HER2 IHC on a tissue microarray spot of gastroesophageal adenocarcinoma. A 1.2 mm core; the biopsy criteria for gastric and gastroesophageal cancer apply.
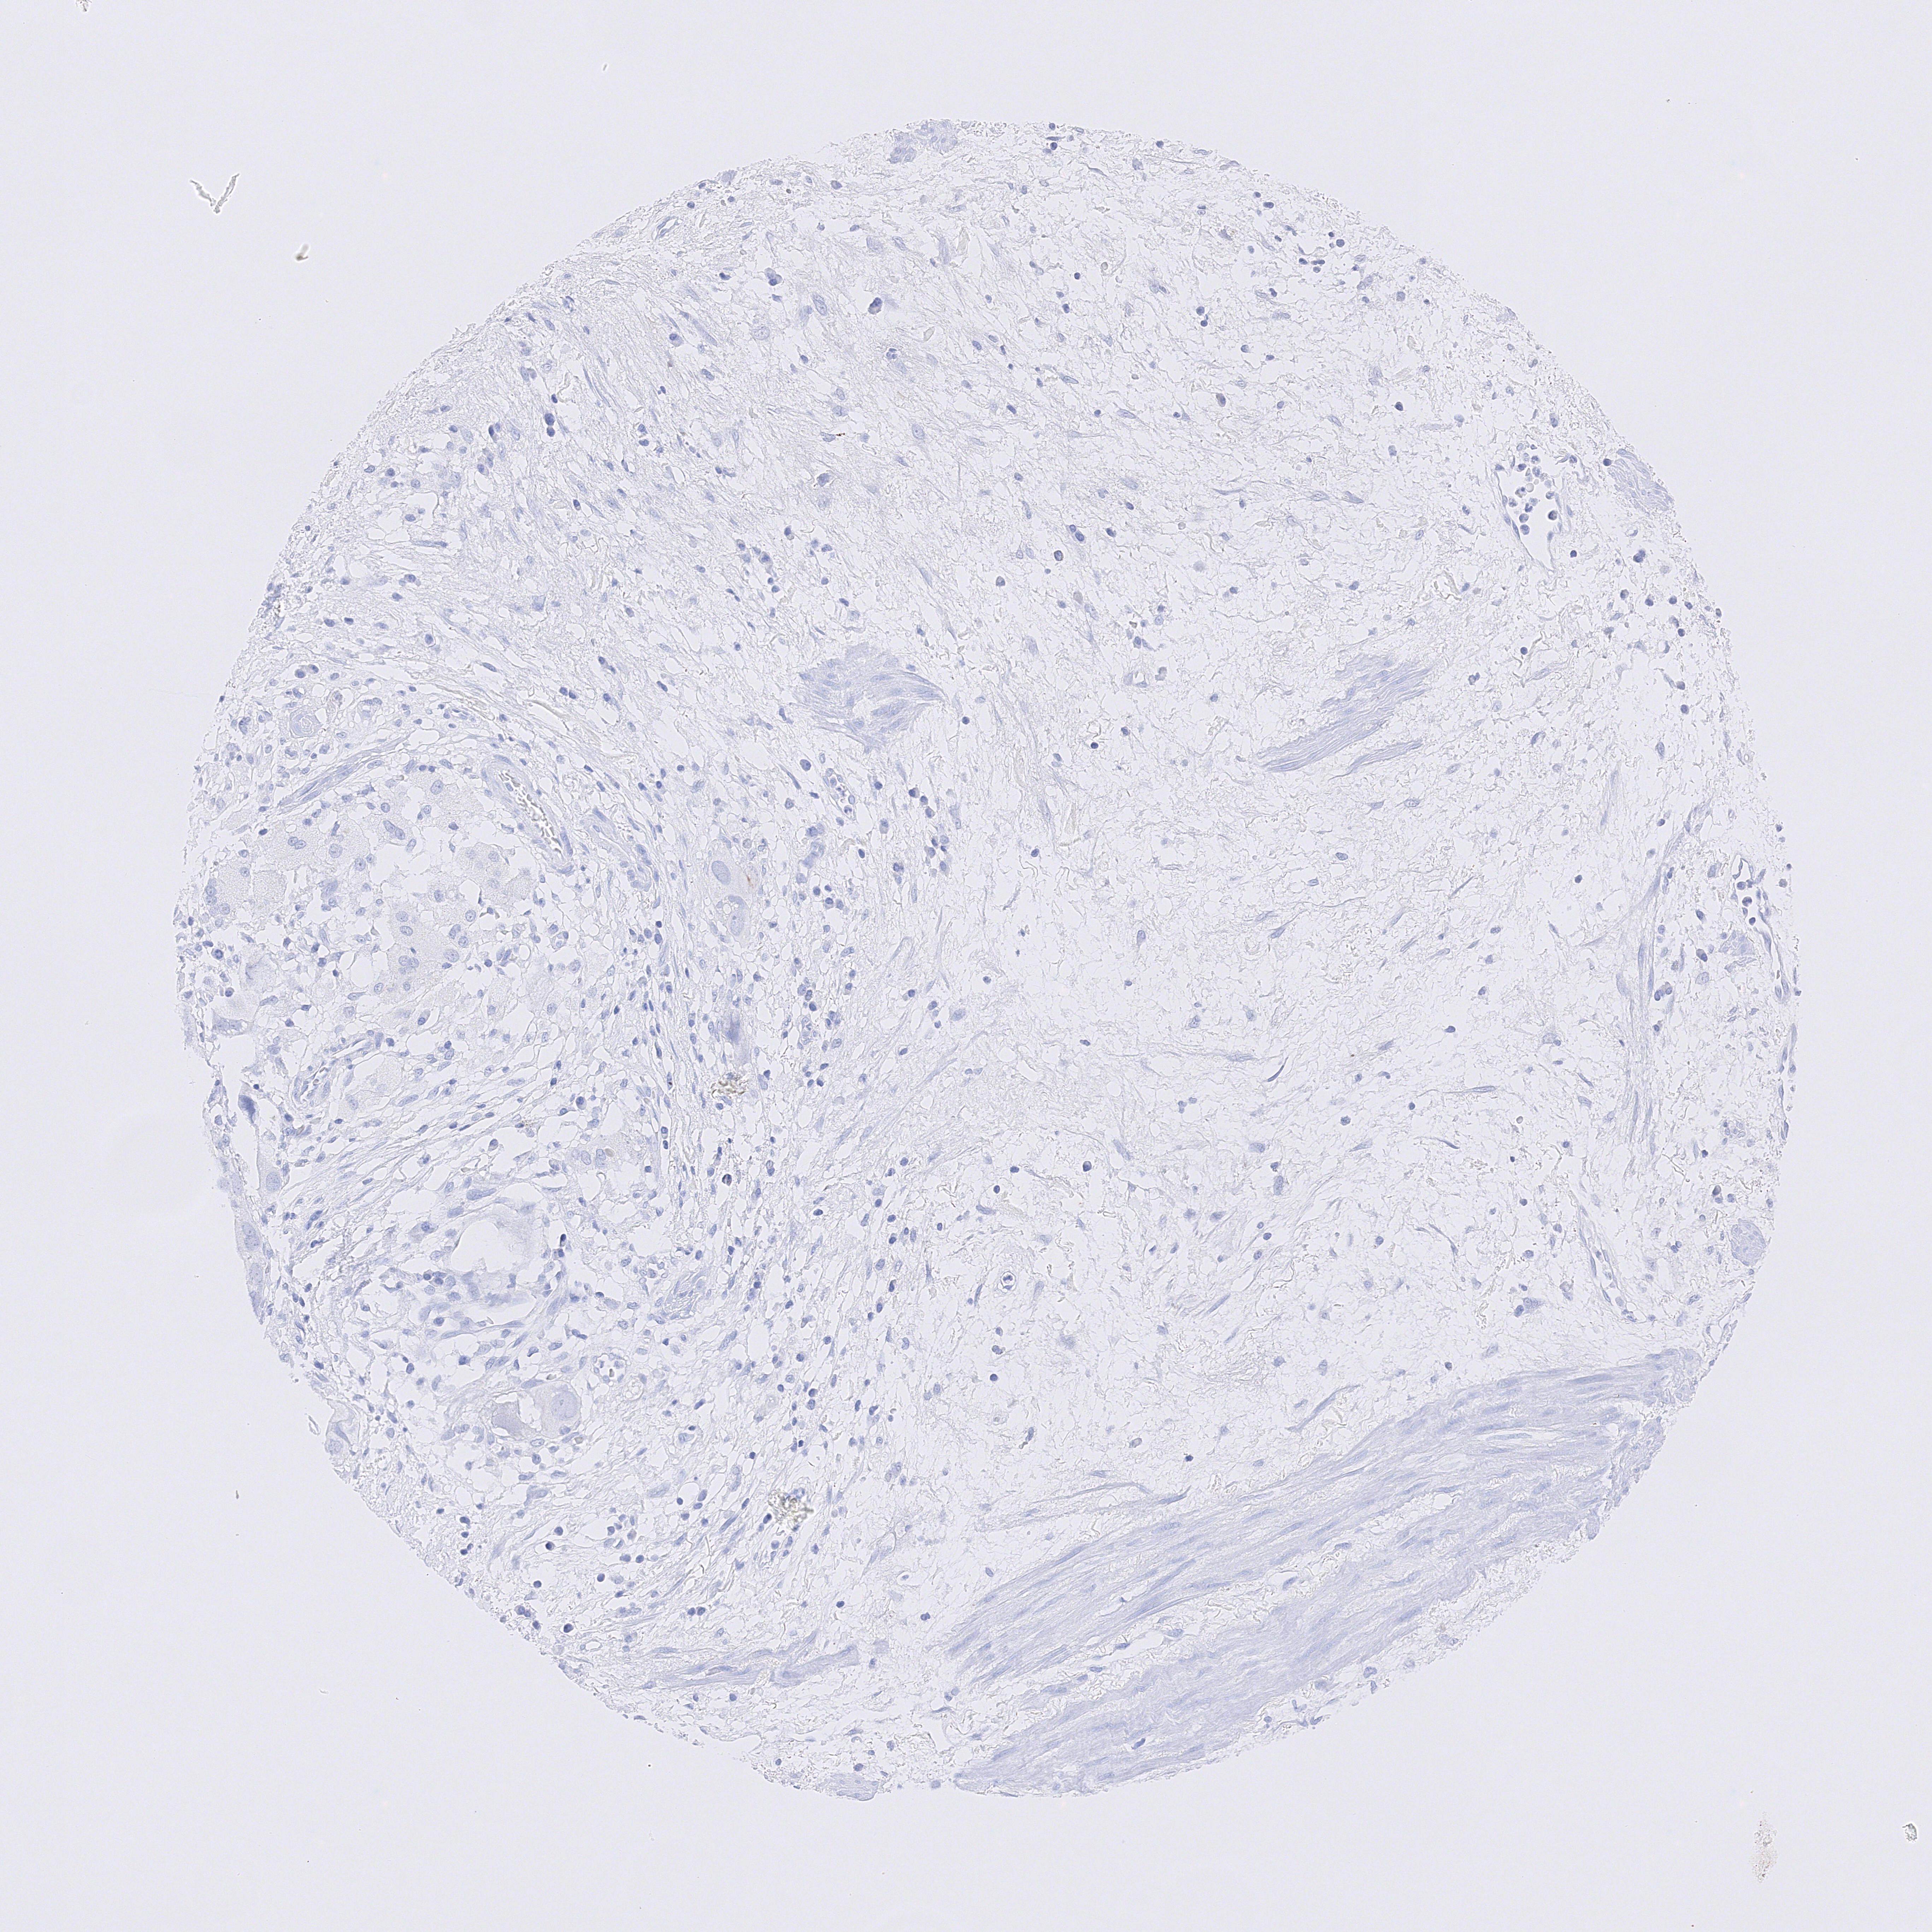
{"her2_score": "0", "interpretation": "negative"}